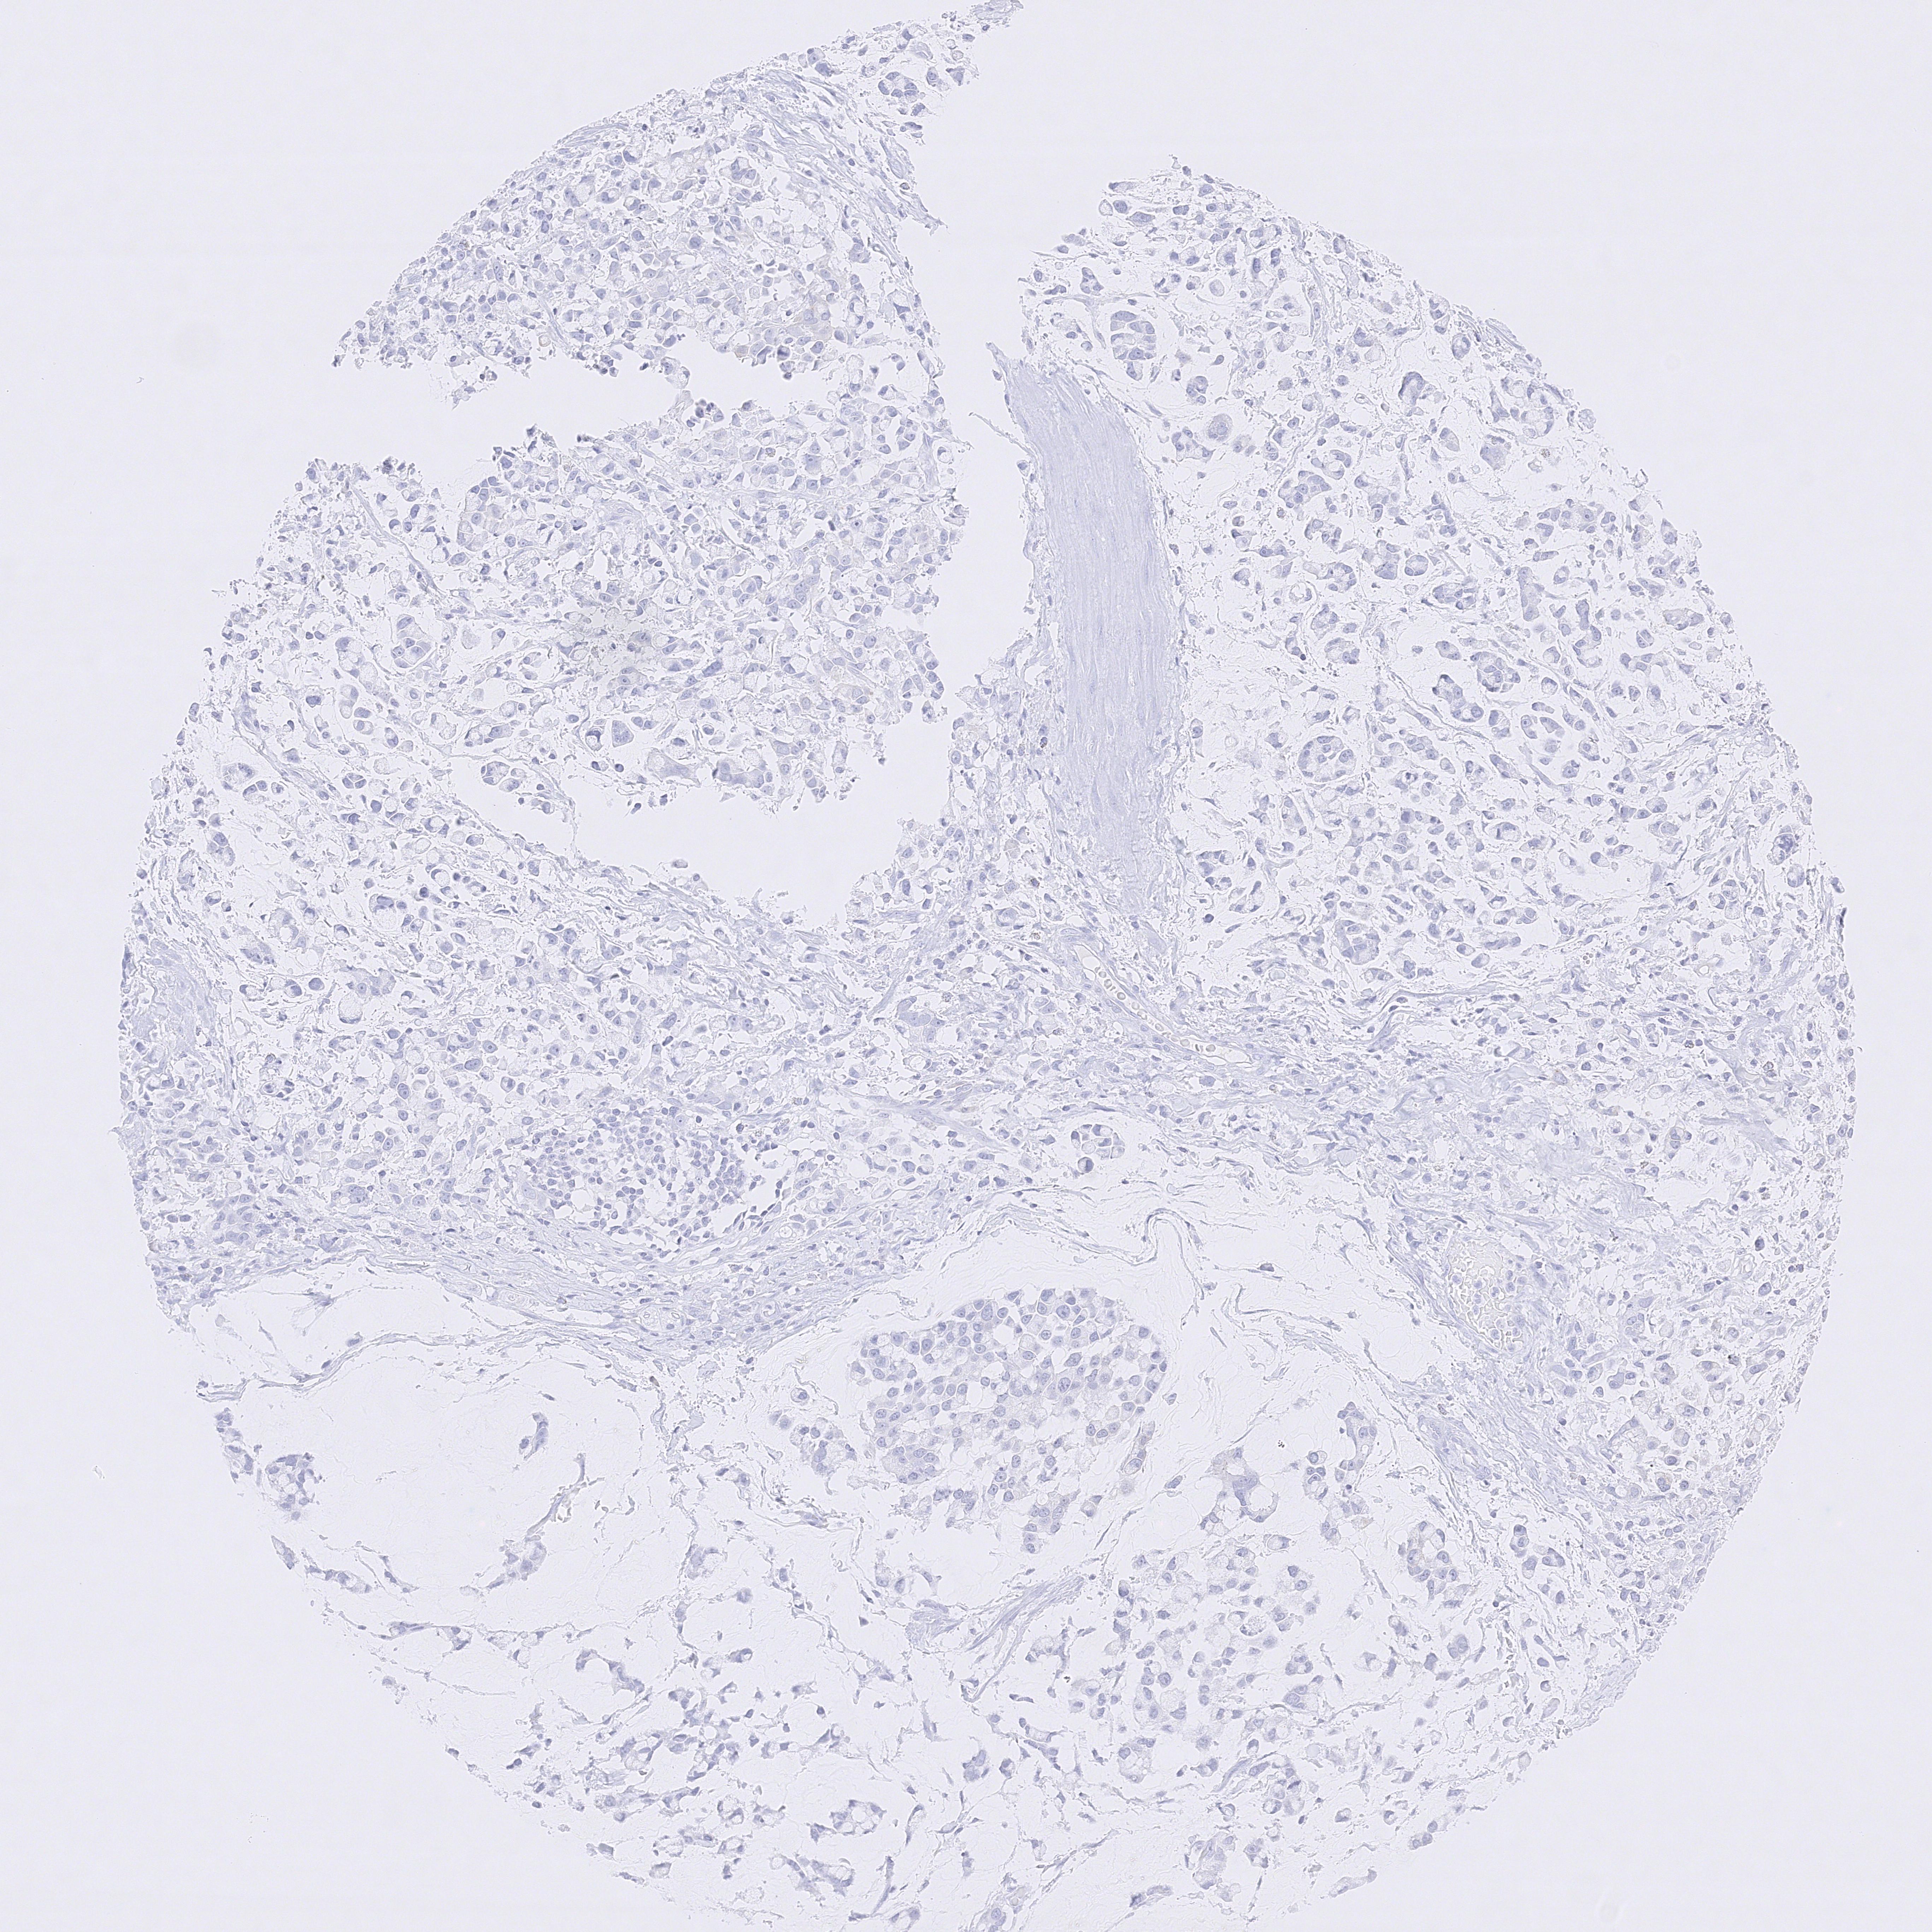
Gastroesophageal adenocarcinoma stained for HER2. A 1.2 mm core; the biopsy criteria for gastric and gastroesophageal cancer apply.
HER2 IHC score: 0, negative. This score means no membrane staining, or staining in fewer than 5 tumor cells.